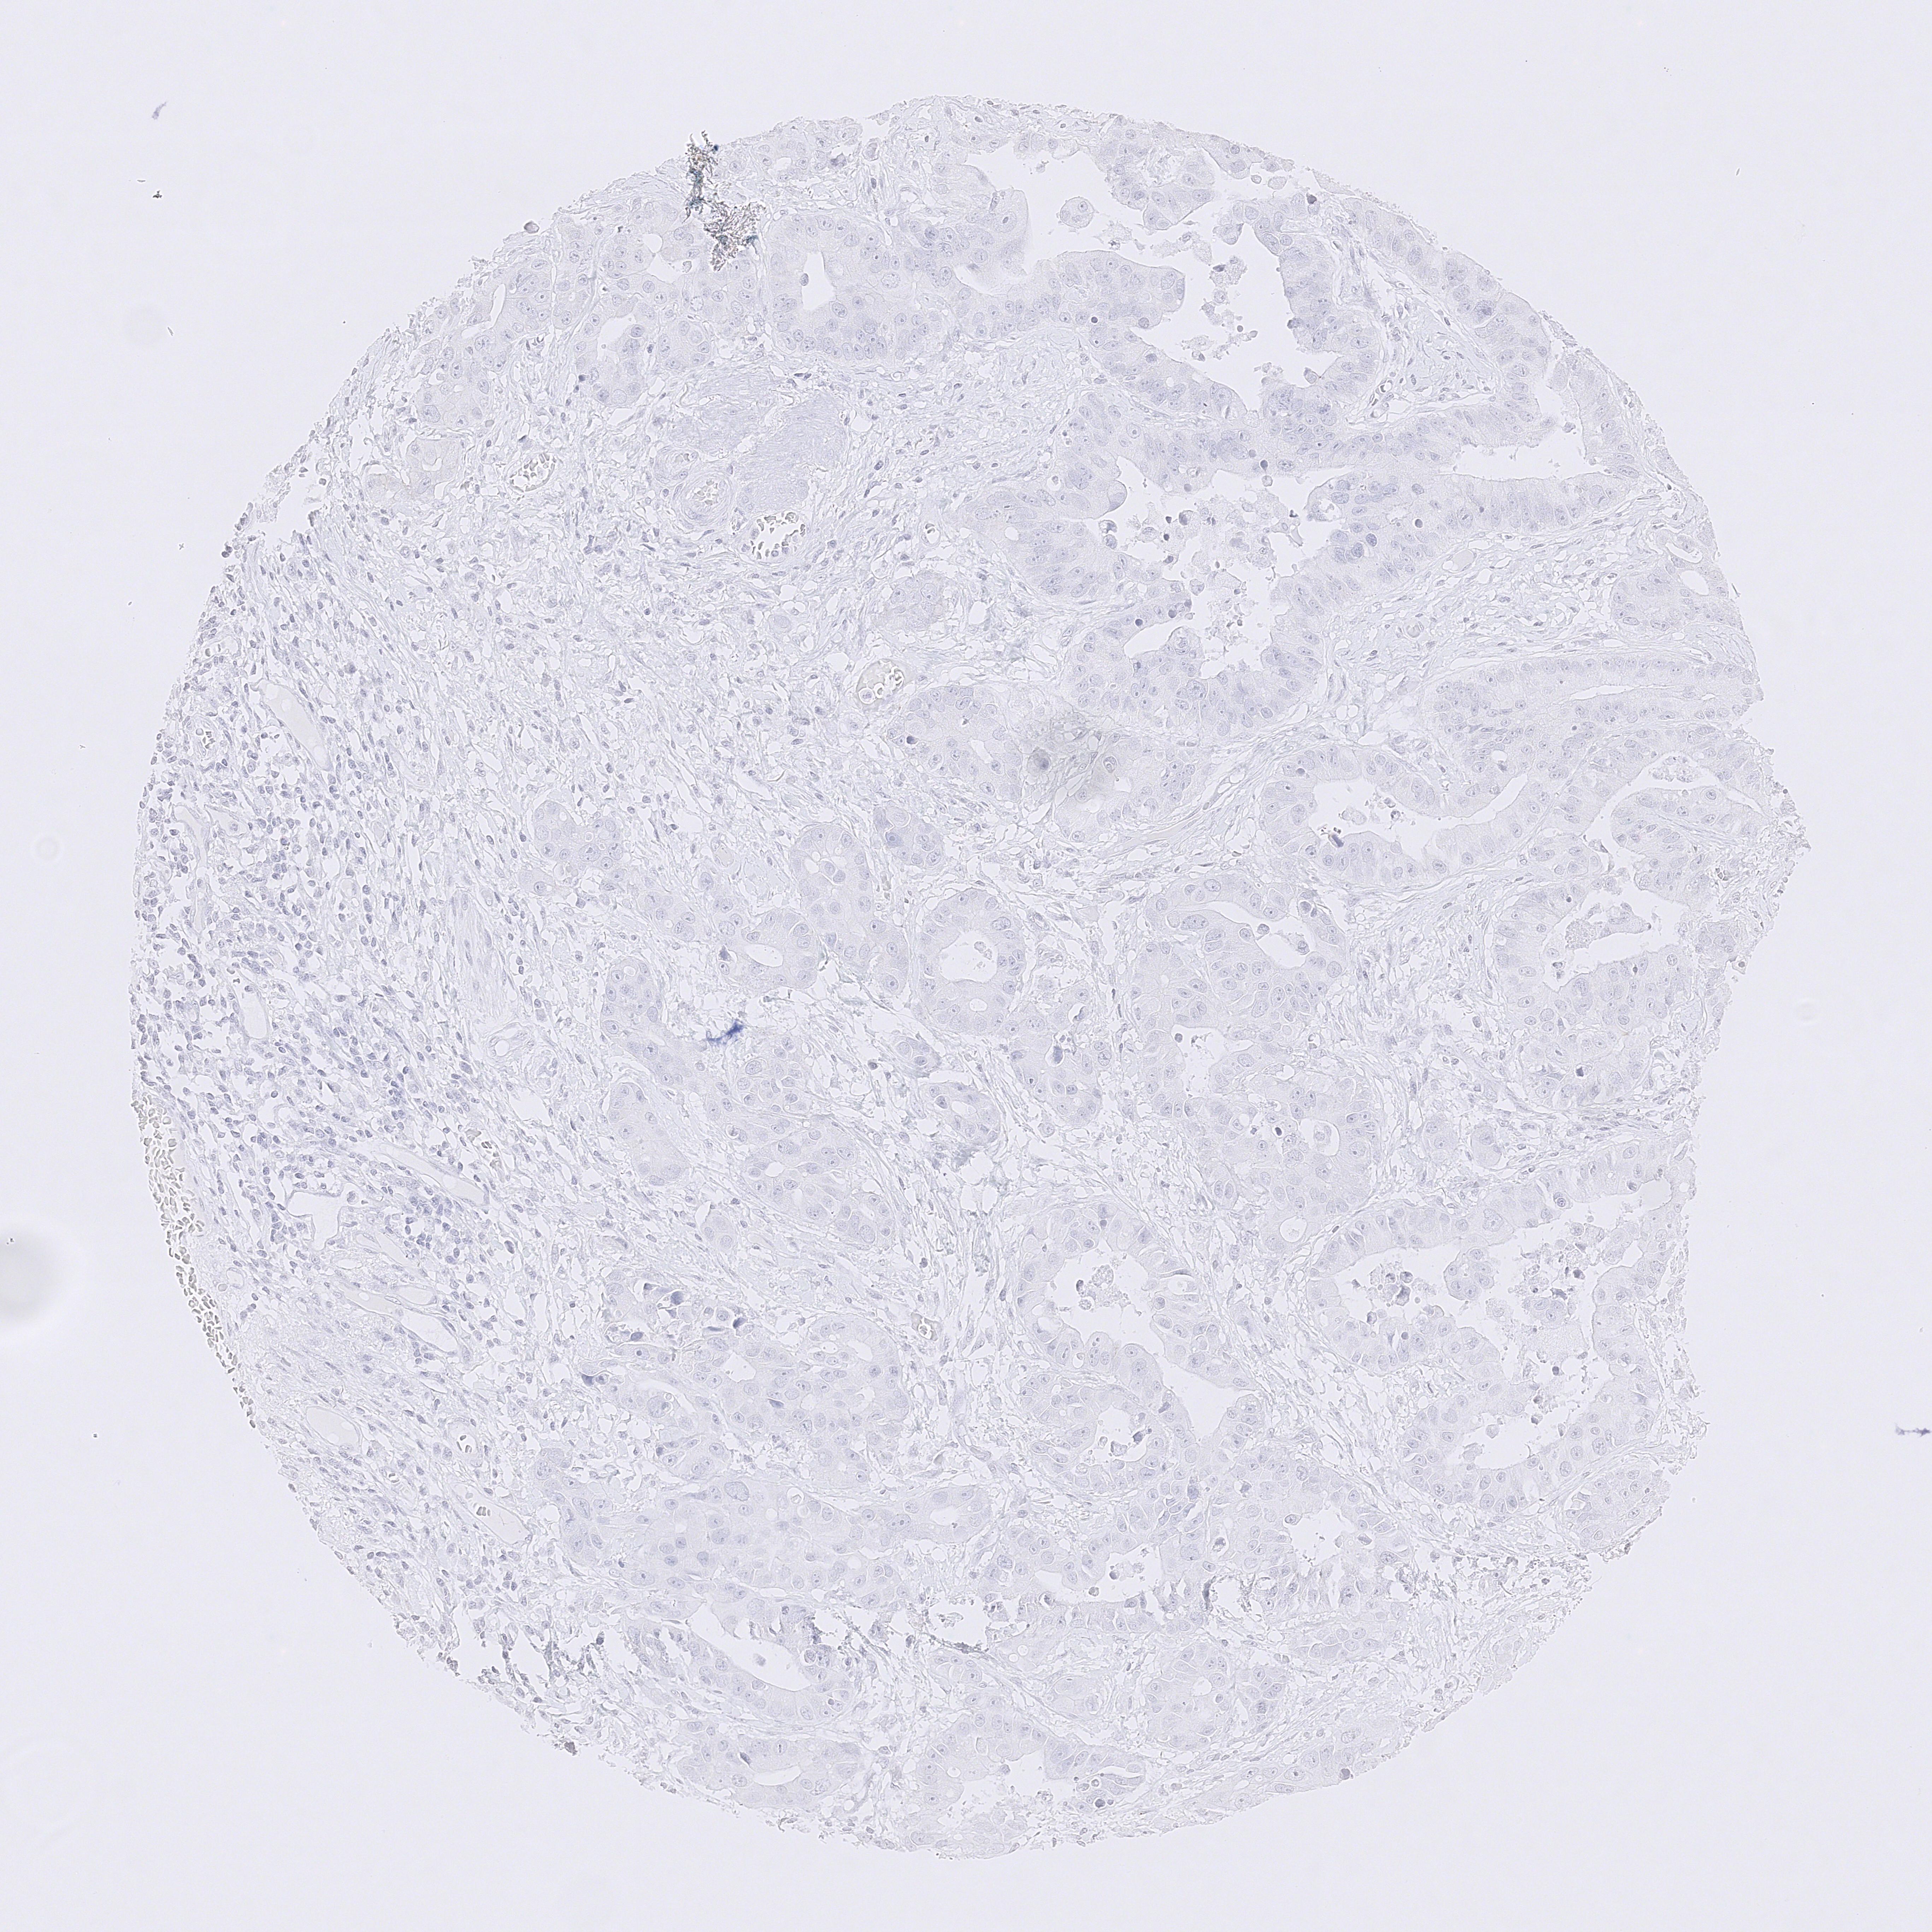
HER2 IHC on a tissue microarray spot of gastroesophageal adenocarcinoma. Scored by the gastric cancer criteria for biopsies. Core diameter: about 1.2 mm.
IHC score 0, defined as no membrane staining, or staining in fewer than 5 tumor cells. The result is negative.